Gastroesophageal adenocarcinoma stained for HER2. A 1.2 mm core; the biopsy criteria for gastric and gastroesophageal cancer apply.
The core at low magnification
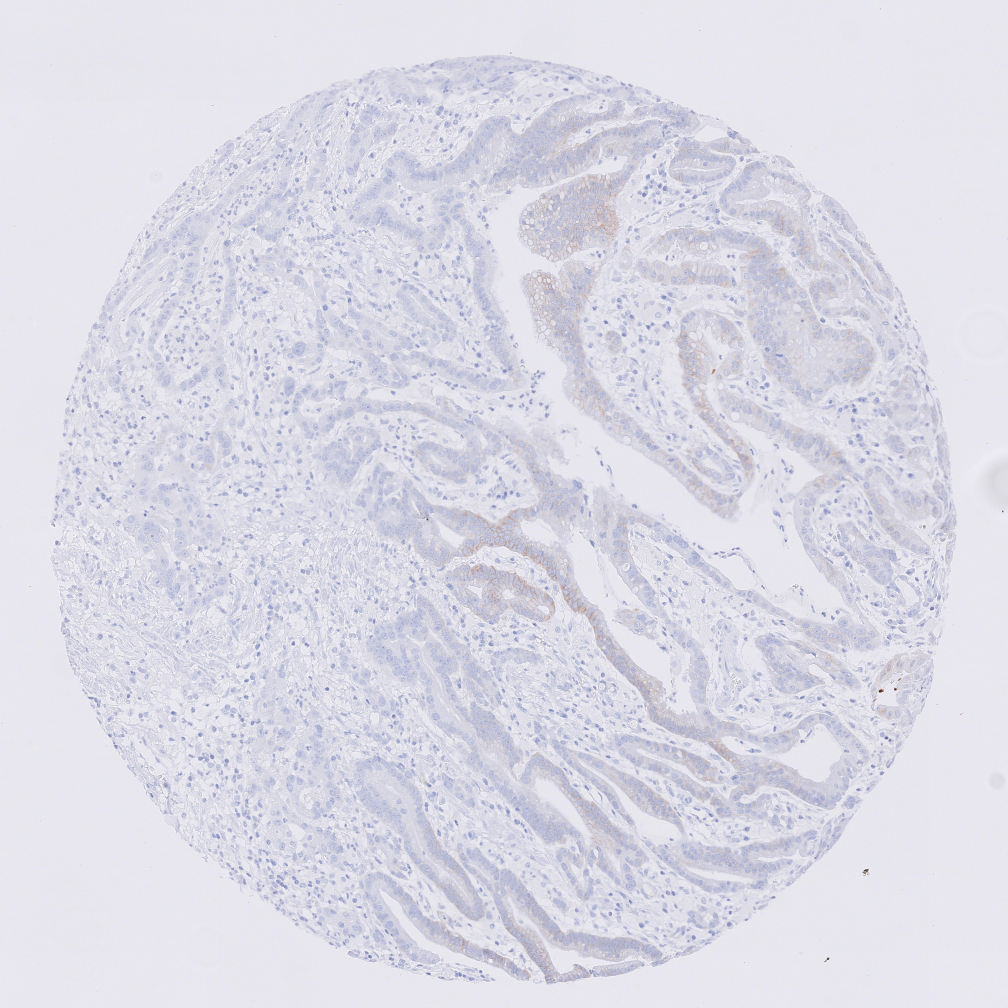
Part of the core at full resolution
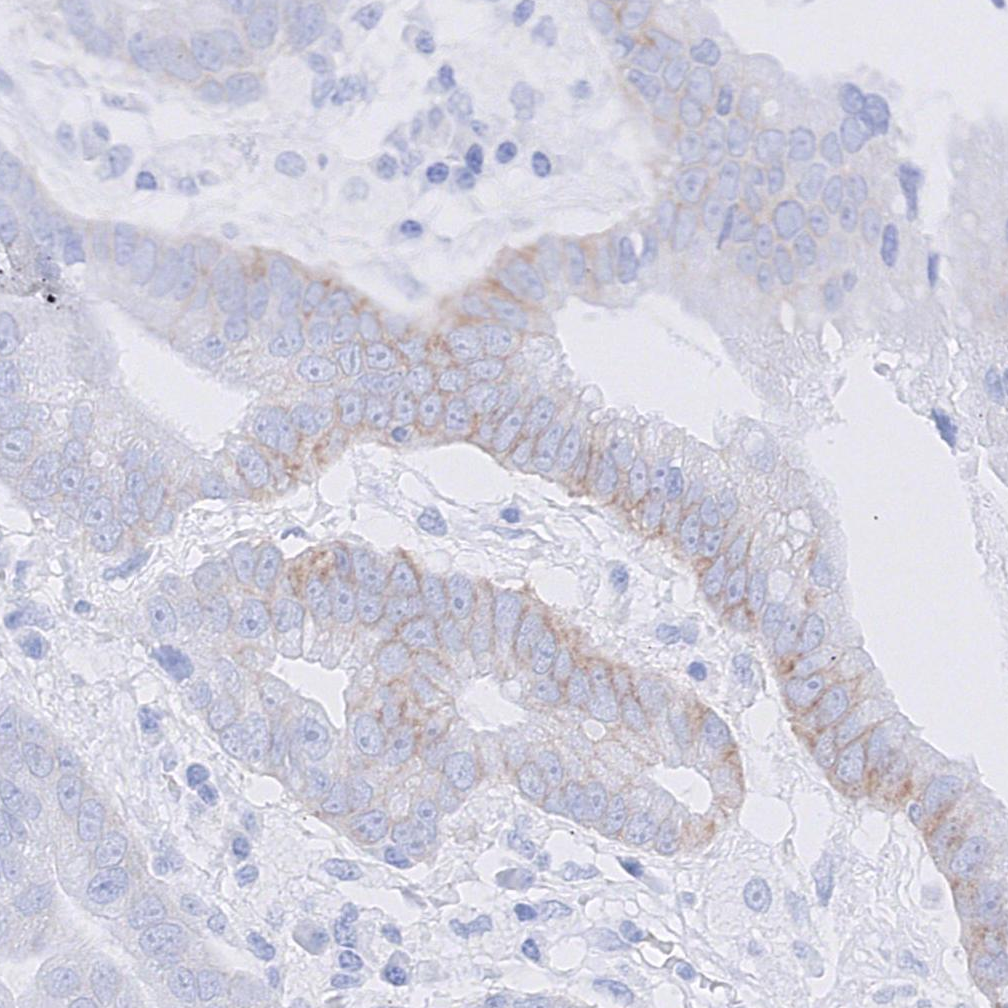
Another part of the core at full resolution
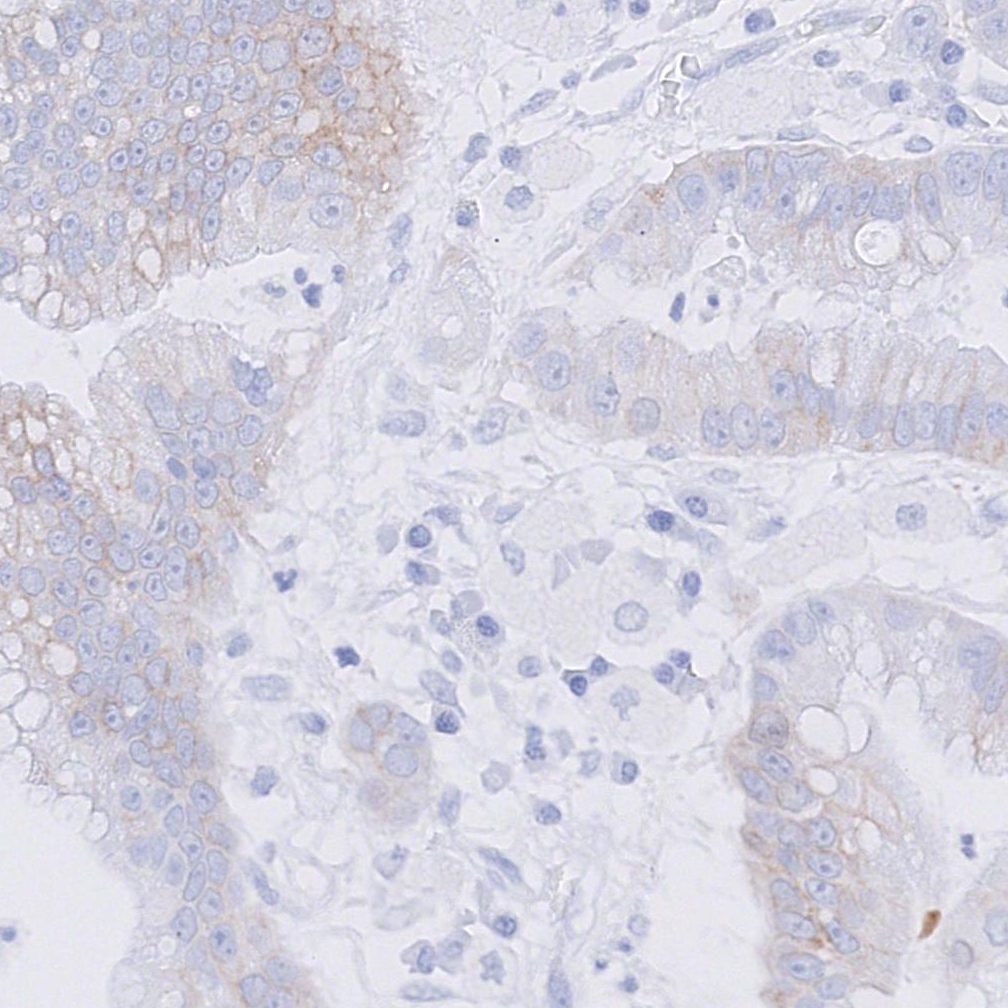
HER2 IHC score: 2+ (equivocal).
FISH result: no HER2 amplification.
Final HER2 status: negative.